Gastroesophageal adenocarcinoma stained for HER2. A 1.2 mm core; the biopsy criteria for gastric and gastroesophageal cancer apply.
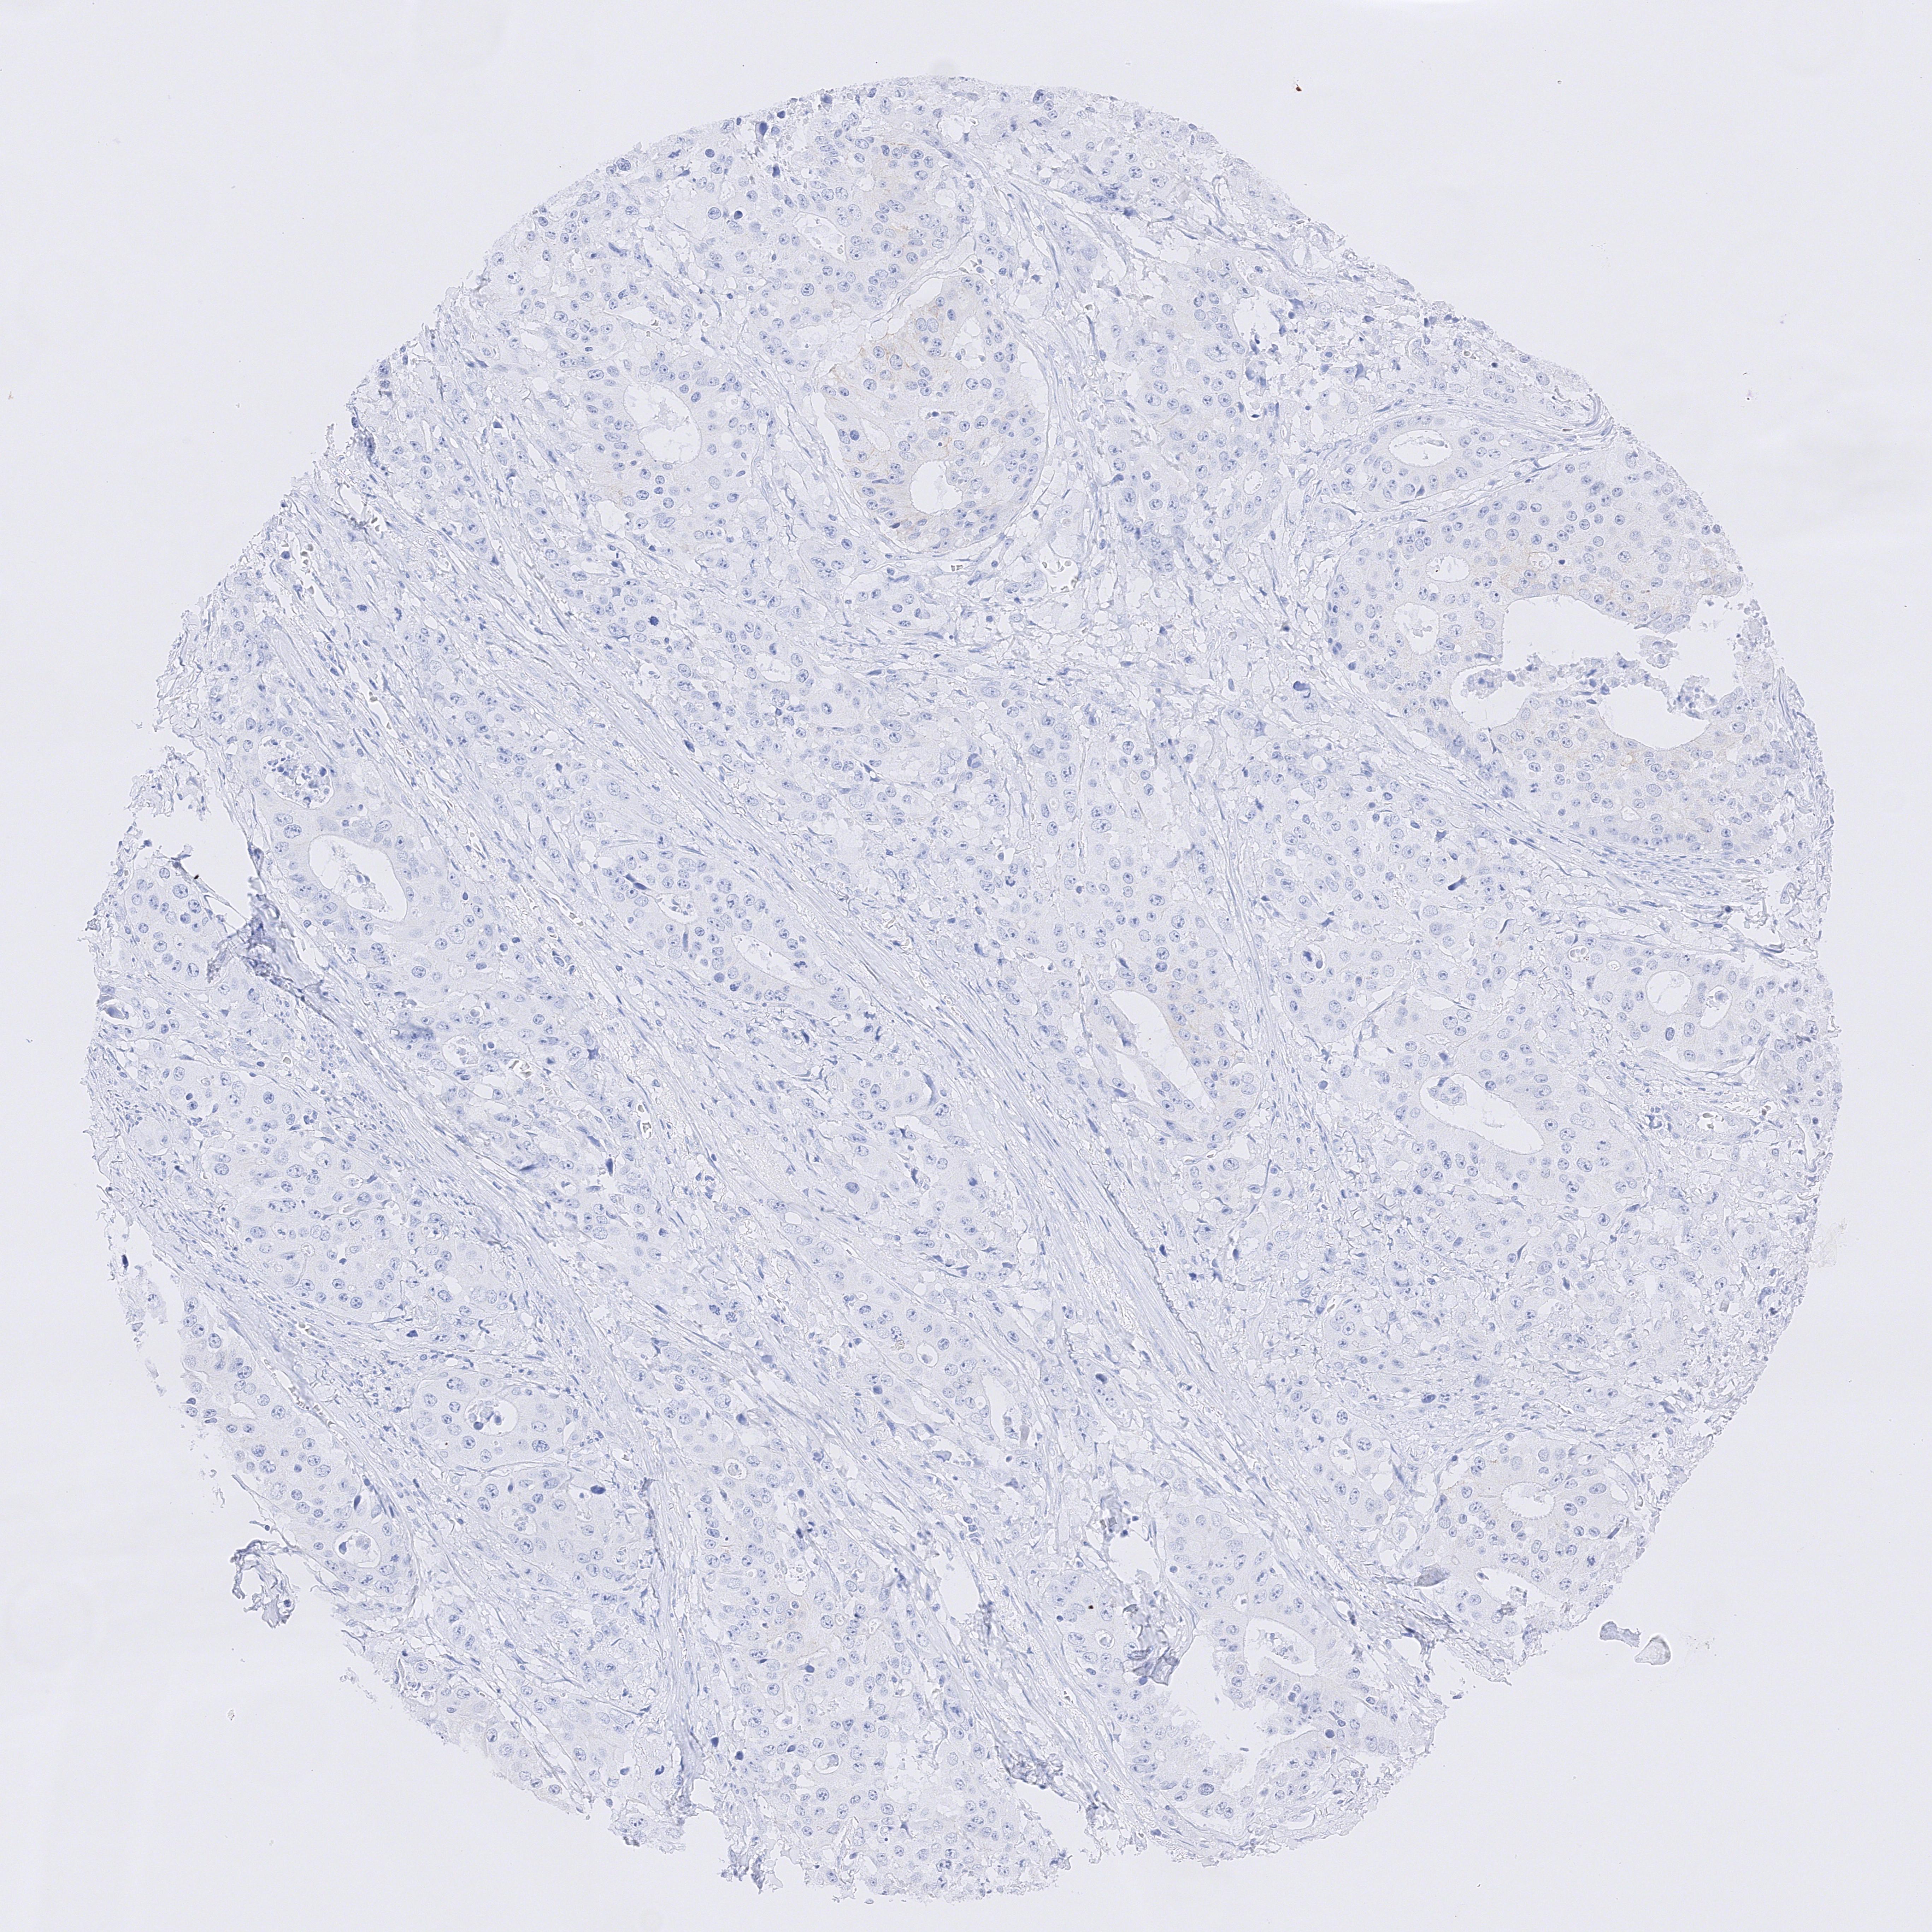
This core's HER2 status is negative.